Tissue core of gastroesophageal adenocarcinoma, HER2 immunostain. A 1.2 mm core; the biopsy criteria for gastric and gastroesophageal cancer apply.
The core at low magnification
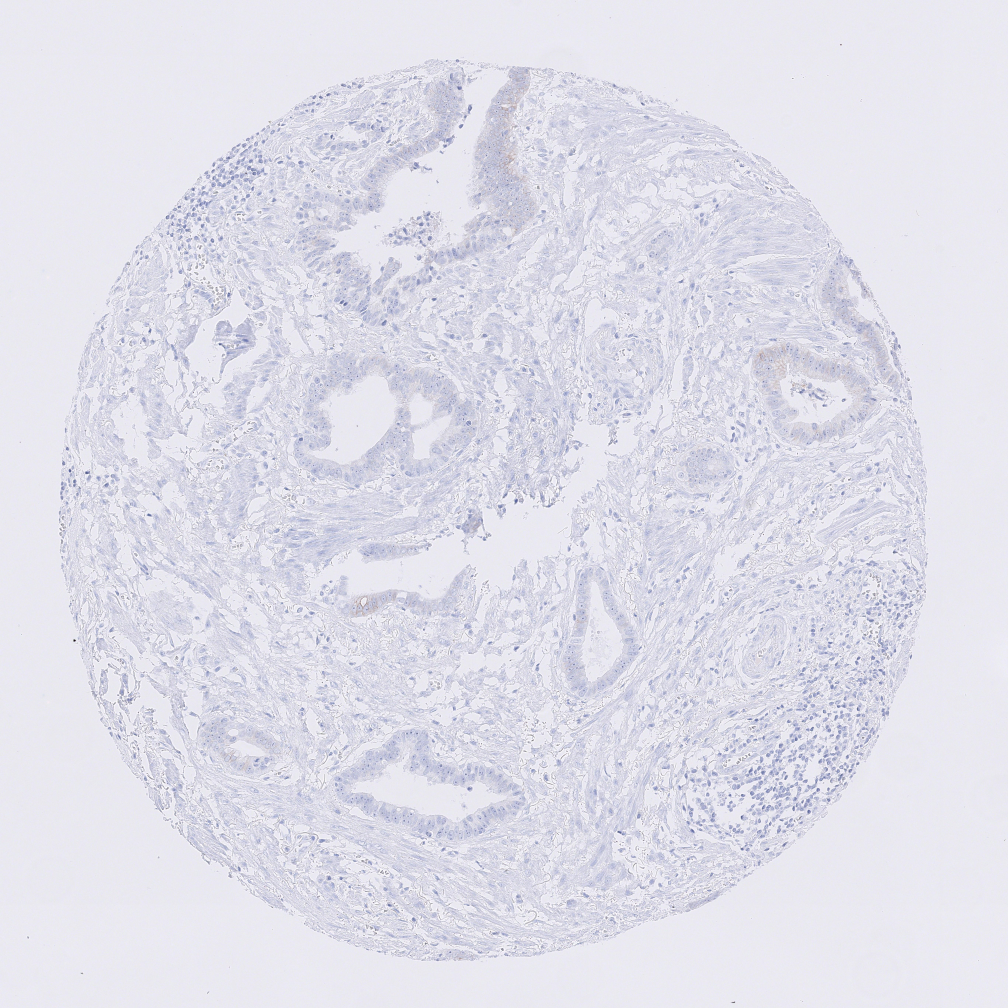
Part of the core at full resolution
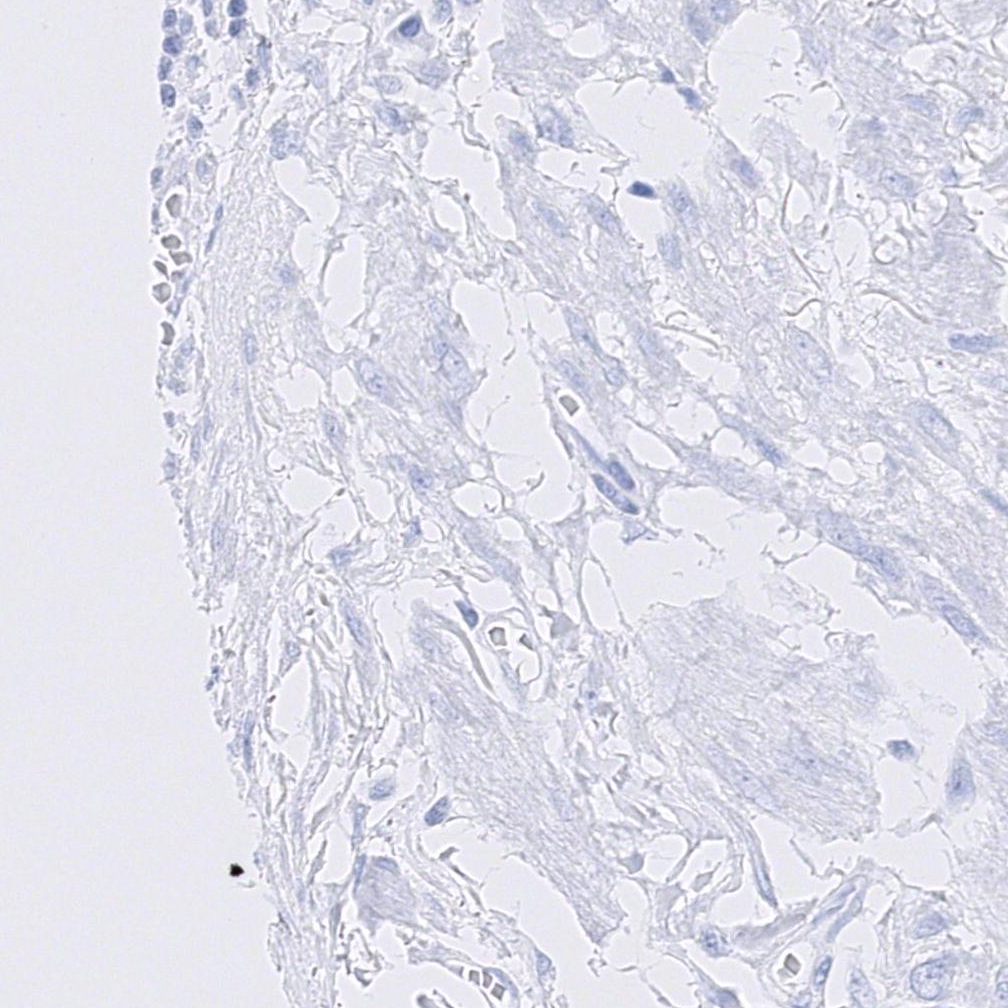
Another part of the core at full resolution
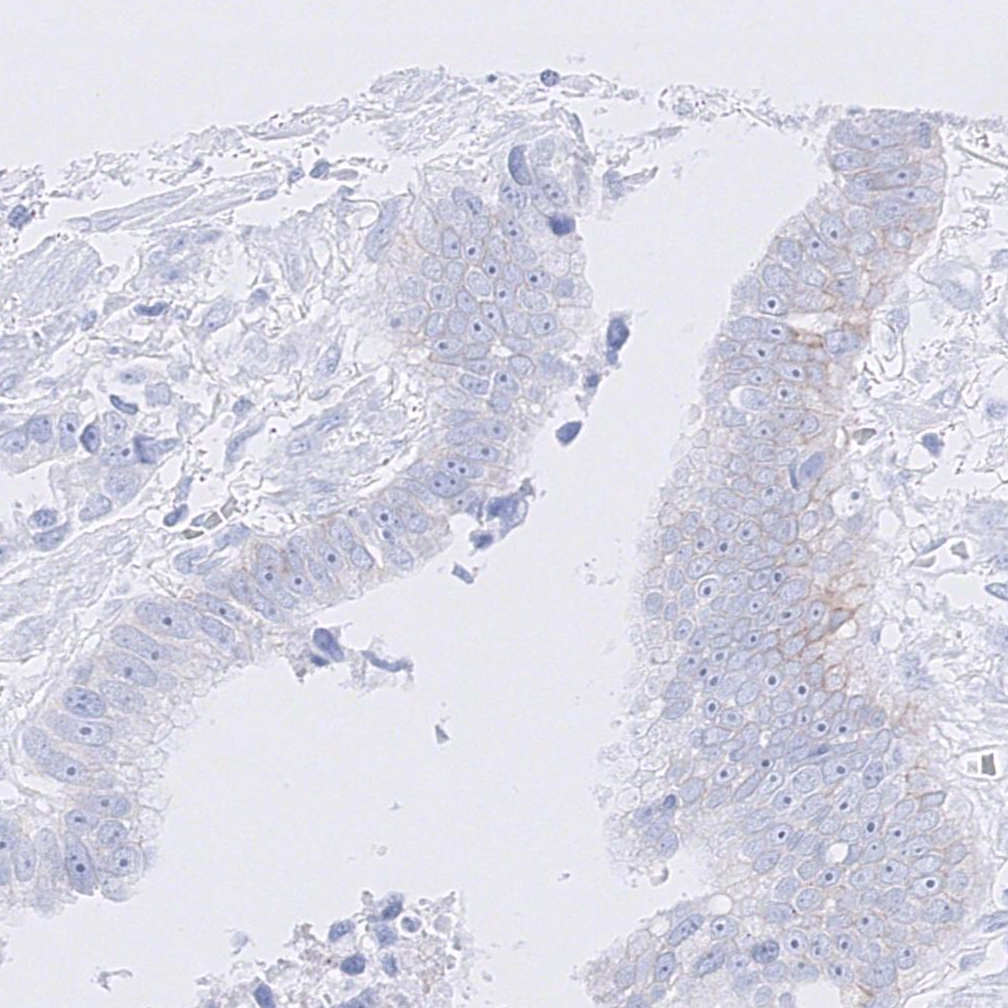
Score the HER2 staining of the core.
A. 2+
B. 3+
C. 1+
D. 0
D. 0